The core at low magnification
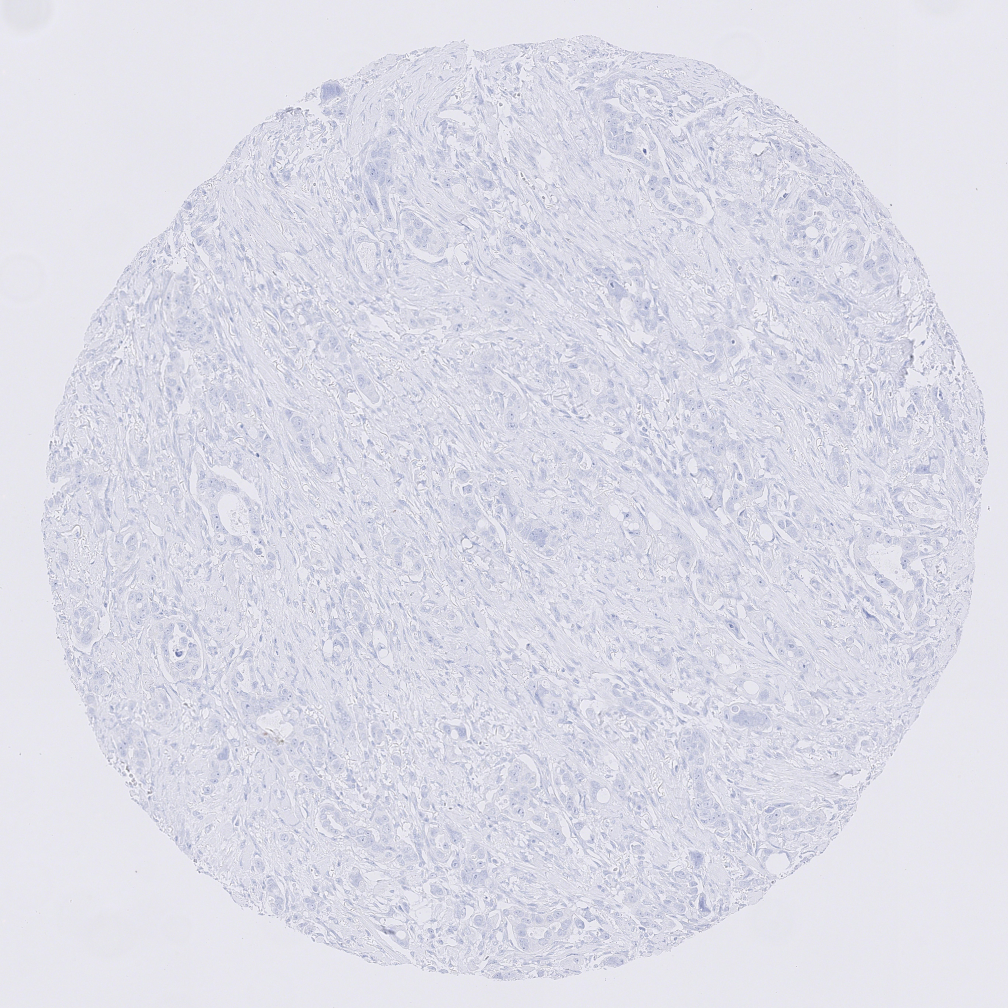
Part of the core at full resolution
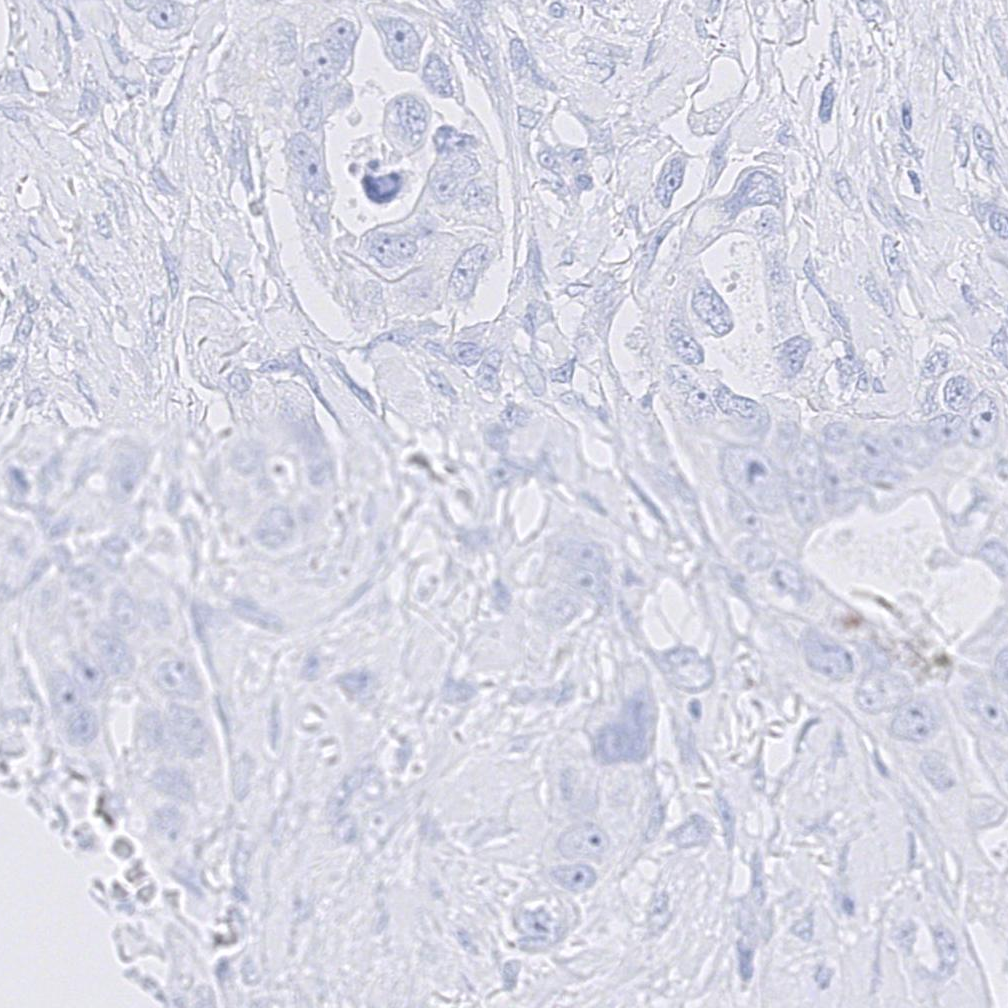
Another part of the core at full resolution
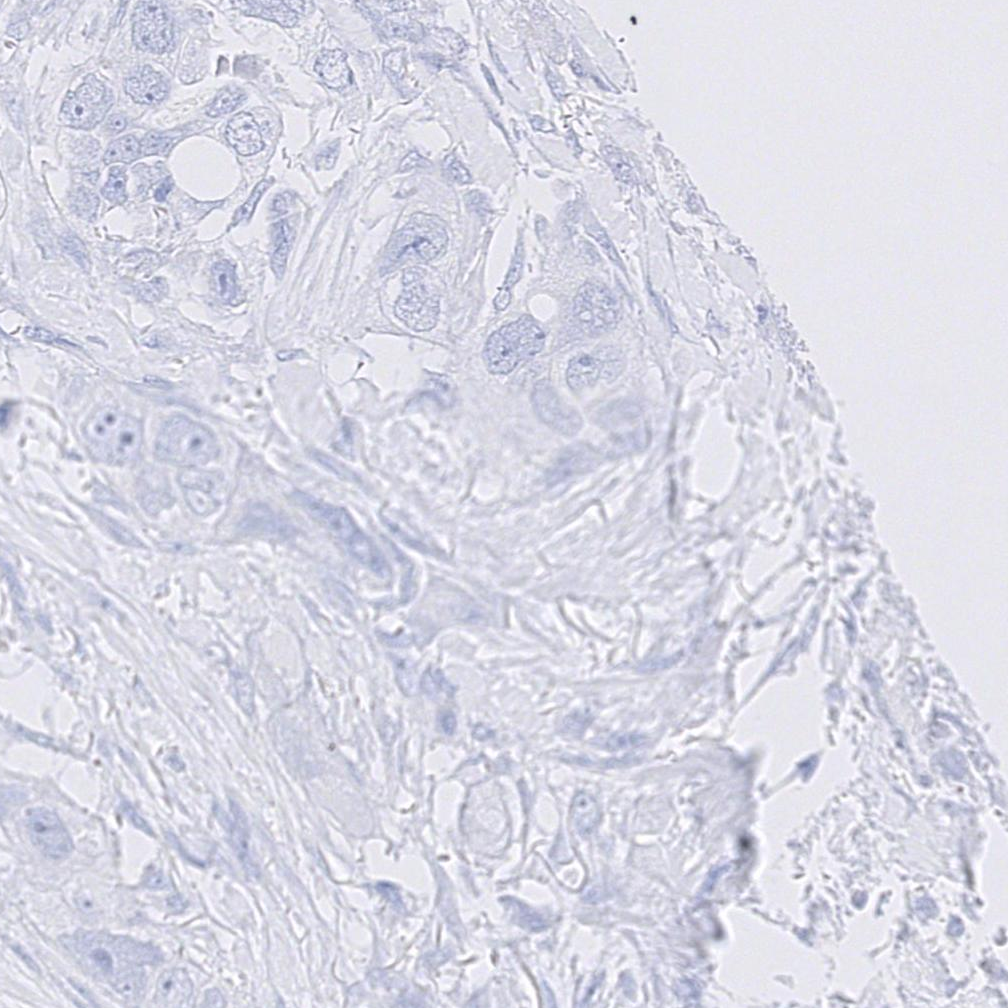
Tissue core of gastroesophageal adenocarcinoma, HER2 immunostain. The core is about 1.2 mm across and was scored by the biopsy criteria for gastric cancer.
HER2 IHC score 0, defined as no membrane staining, or staining in fewer than 5 tumor cells. The result is negative.